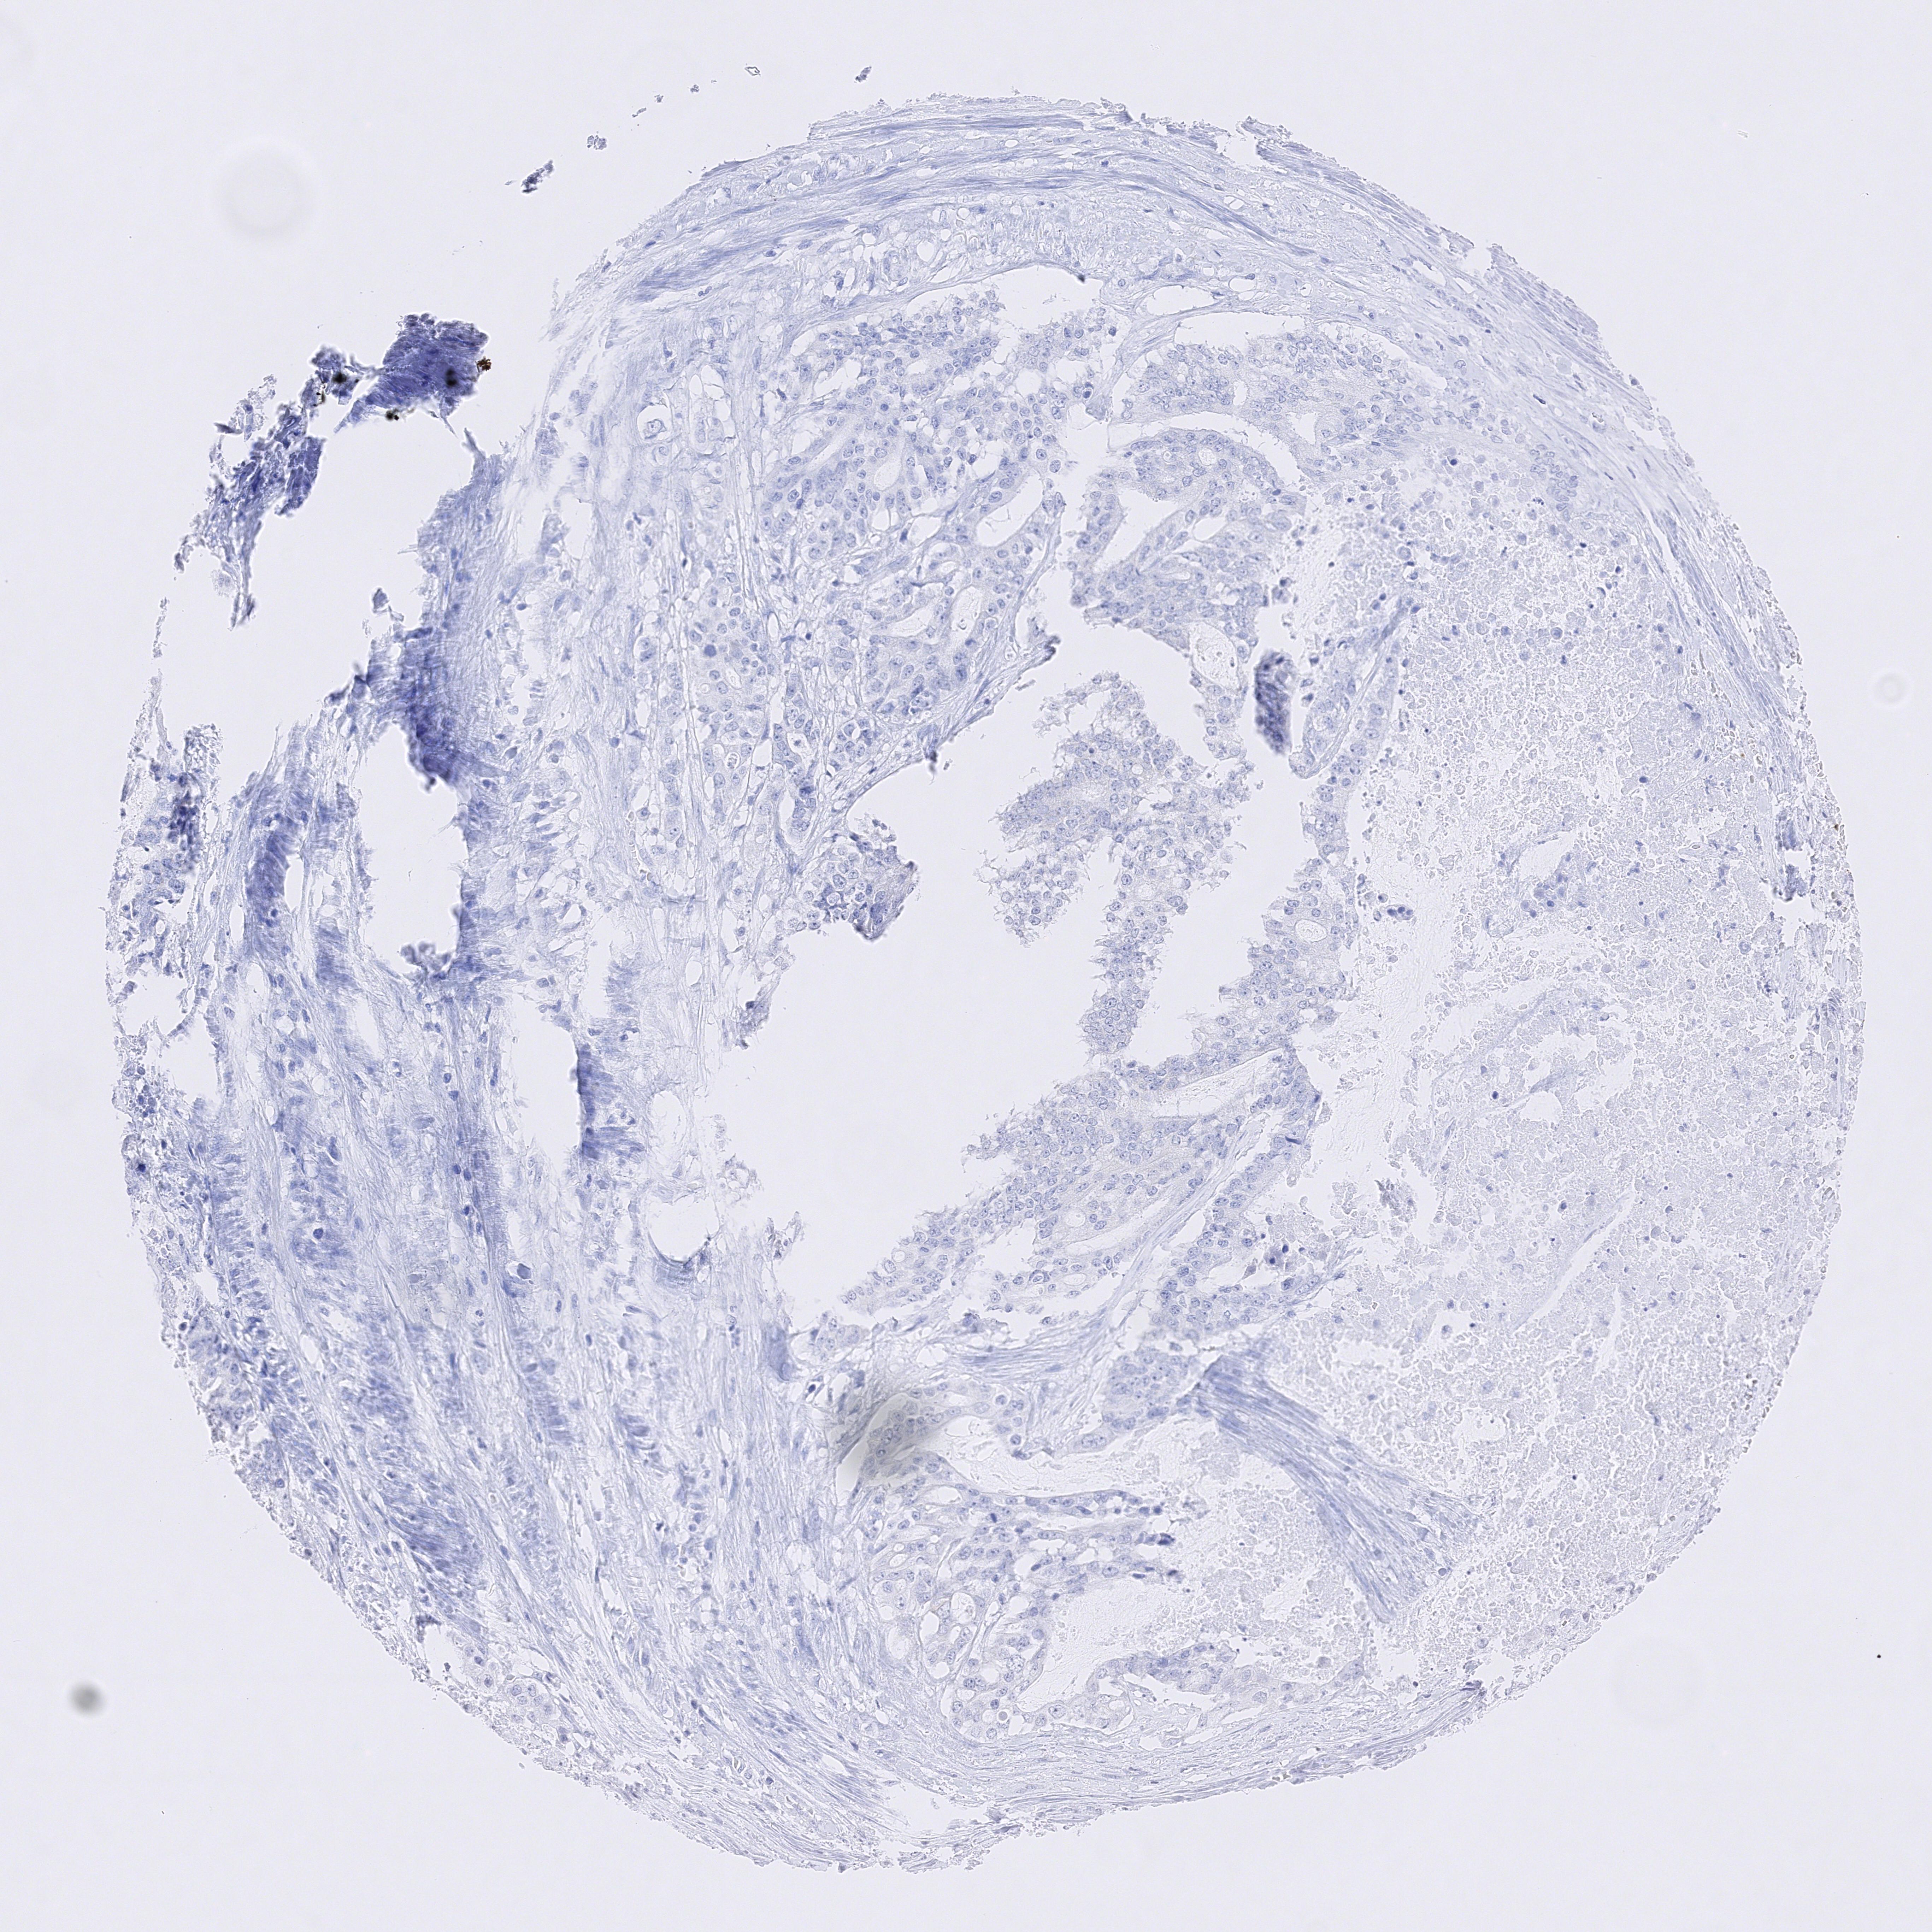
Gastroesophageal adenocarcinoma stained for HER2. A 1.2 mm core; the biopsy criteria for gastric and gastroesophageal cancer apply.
{"her2_score": "0", "interpretation": "negative"}